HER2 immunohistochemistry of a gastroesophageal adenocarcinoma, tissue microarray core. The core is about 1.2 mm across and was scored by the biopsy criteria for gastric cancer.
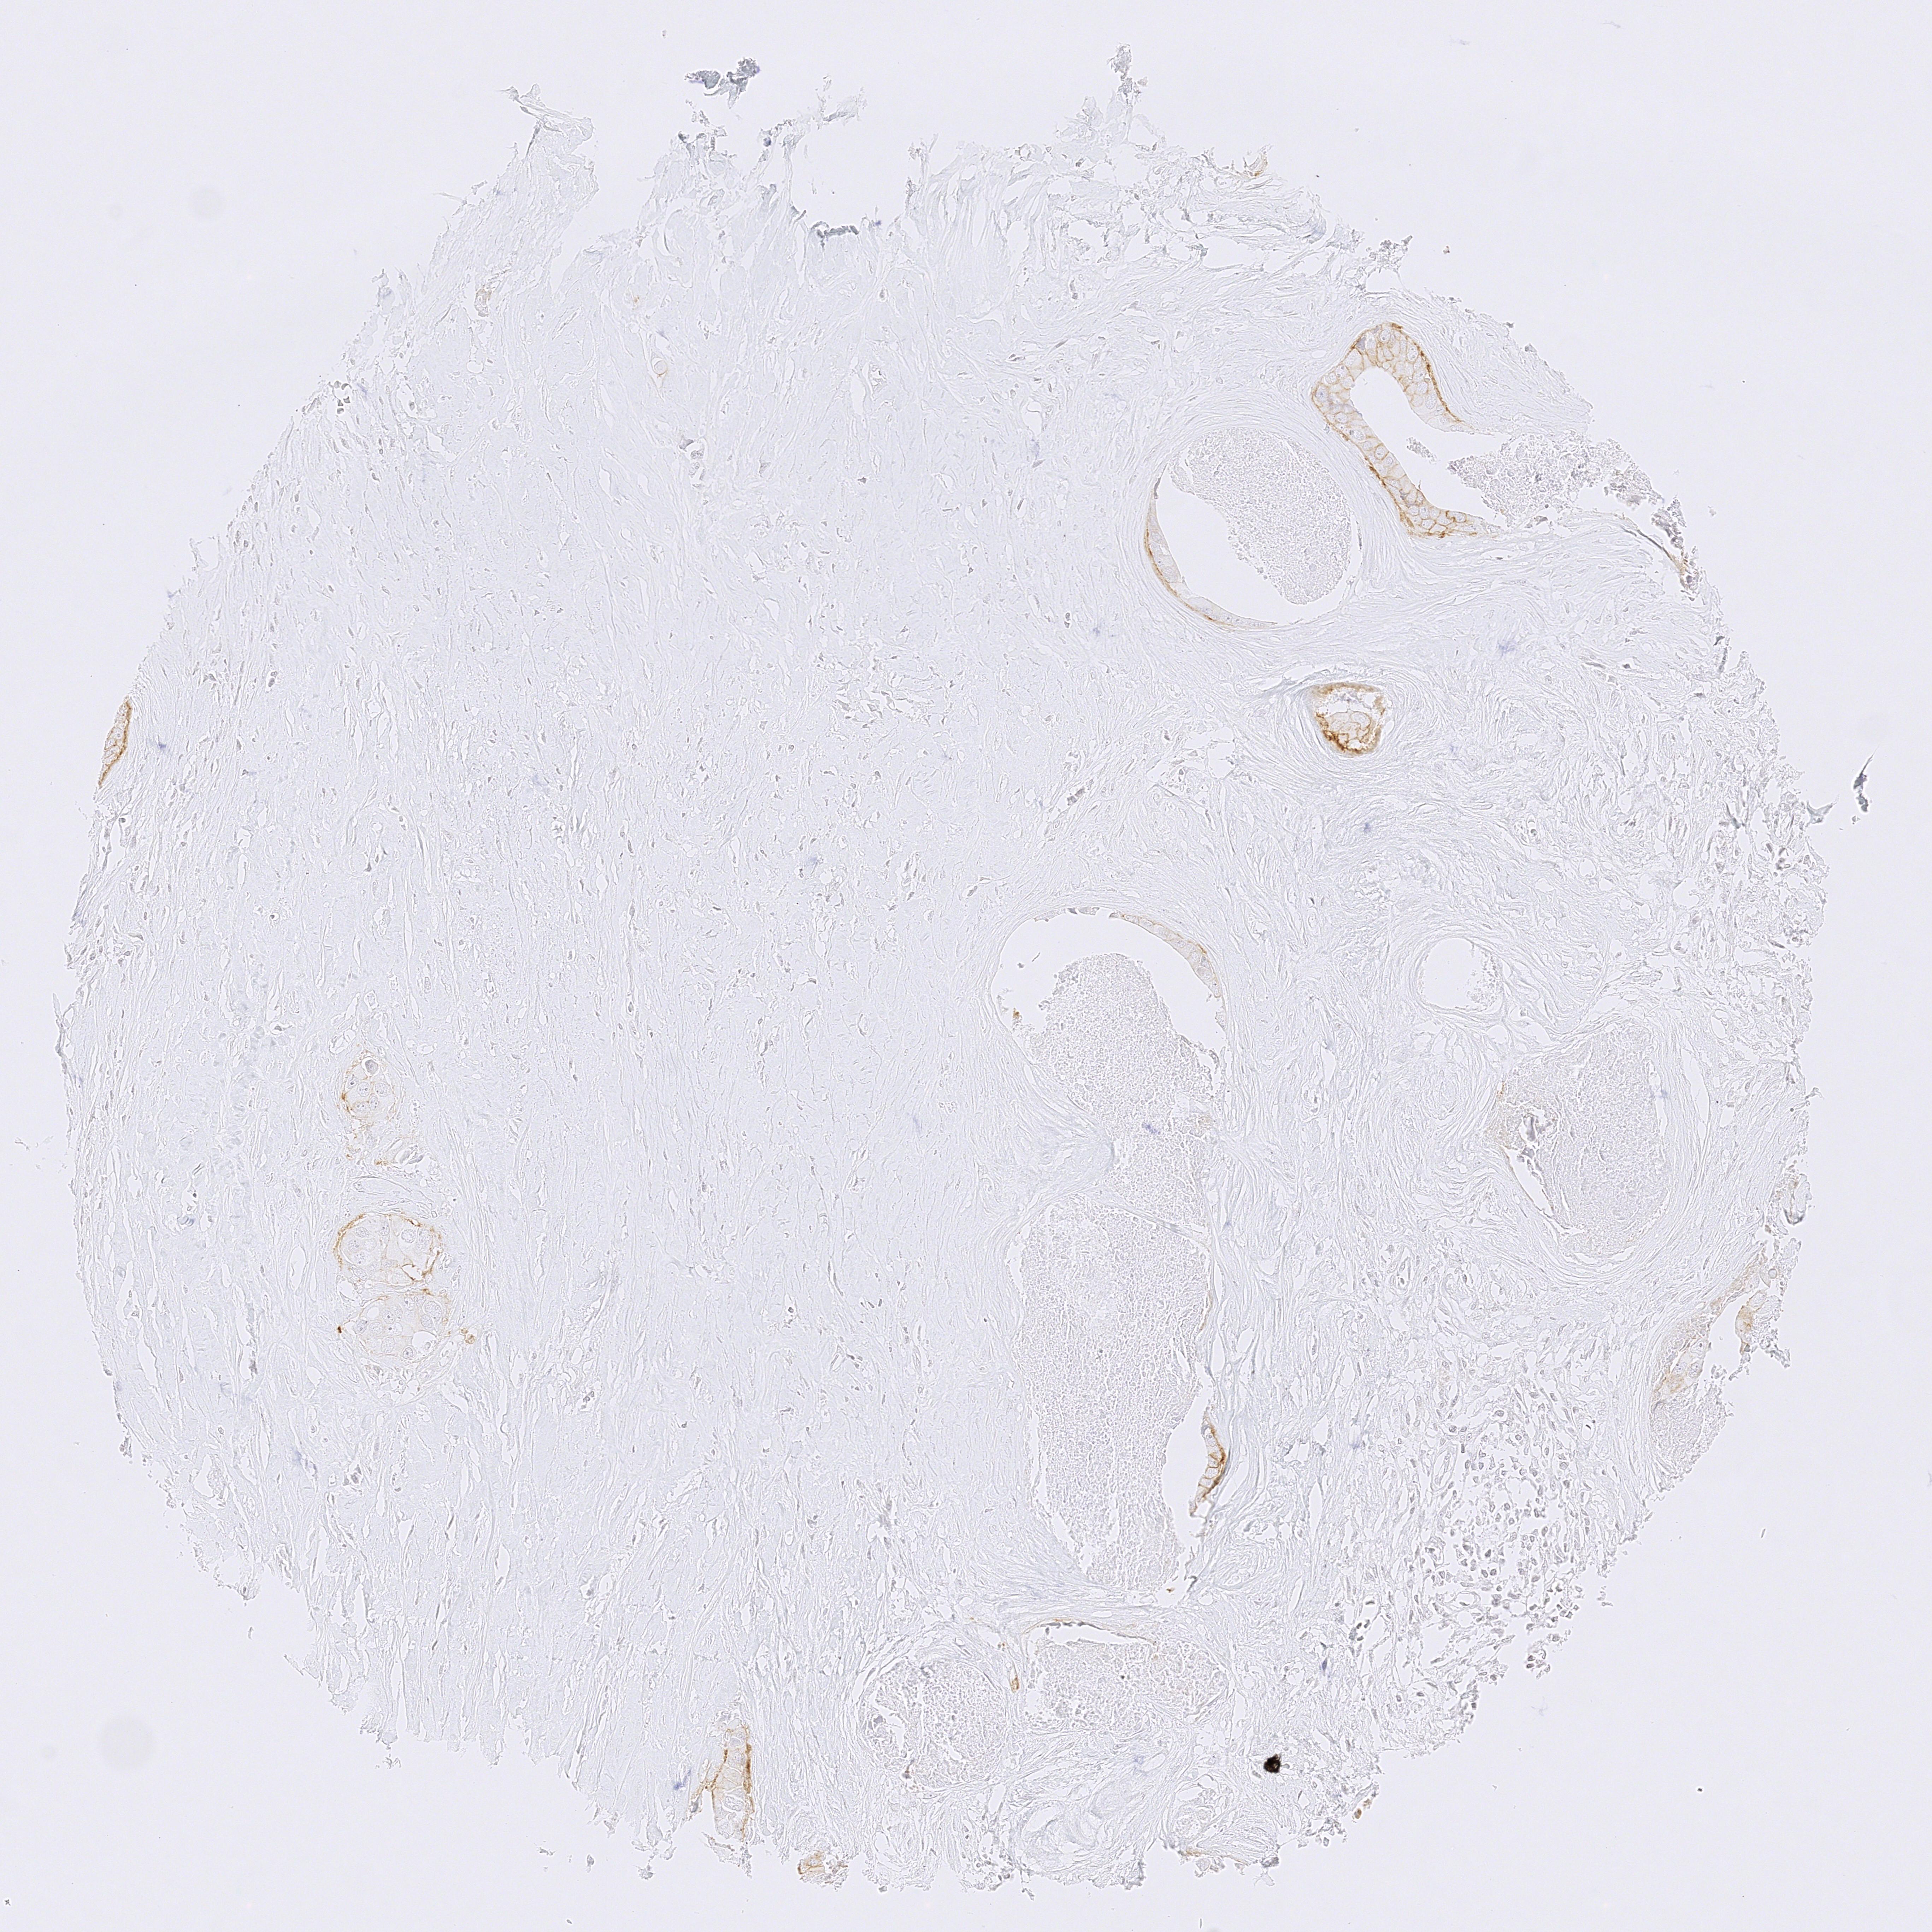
{"her2_score": "2+", "interpretation": "equivocal"}
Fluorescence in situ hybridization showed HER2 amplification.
Final HER2 status: positive.